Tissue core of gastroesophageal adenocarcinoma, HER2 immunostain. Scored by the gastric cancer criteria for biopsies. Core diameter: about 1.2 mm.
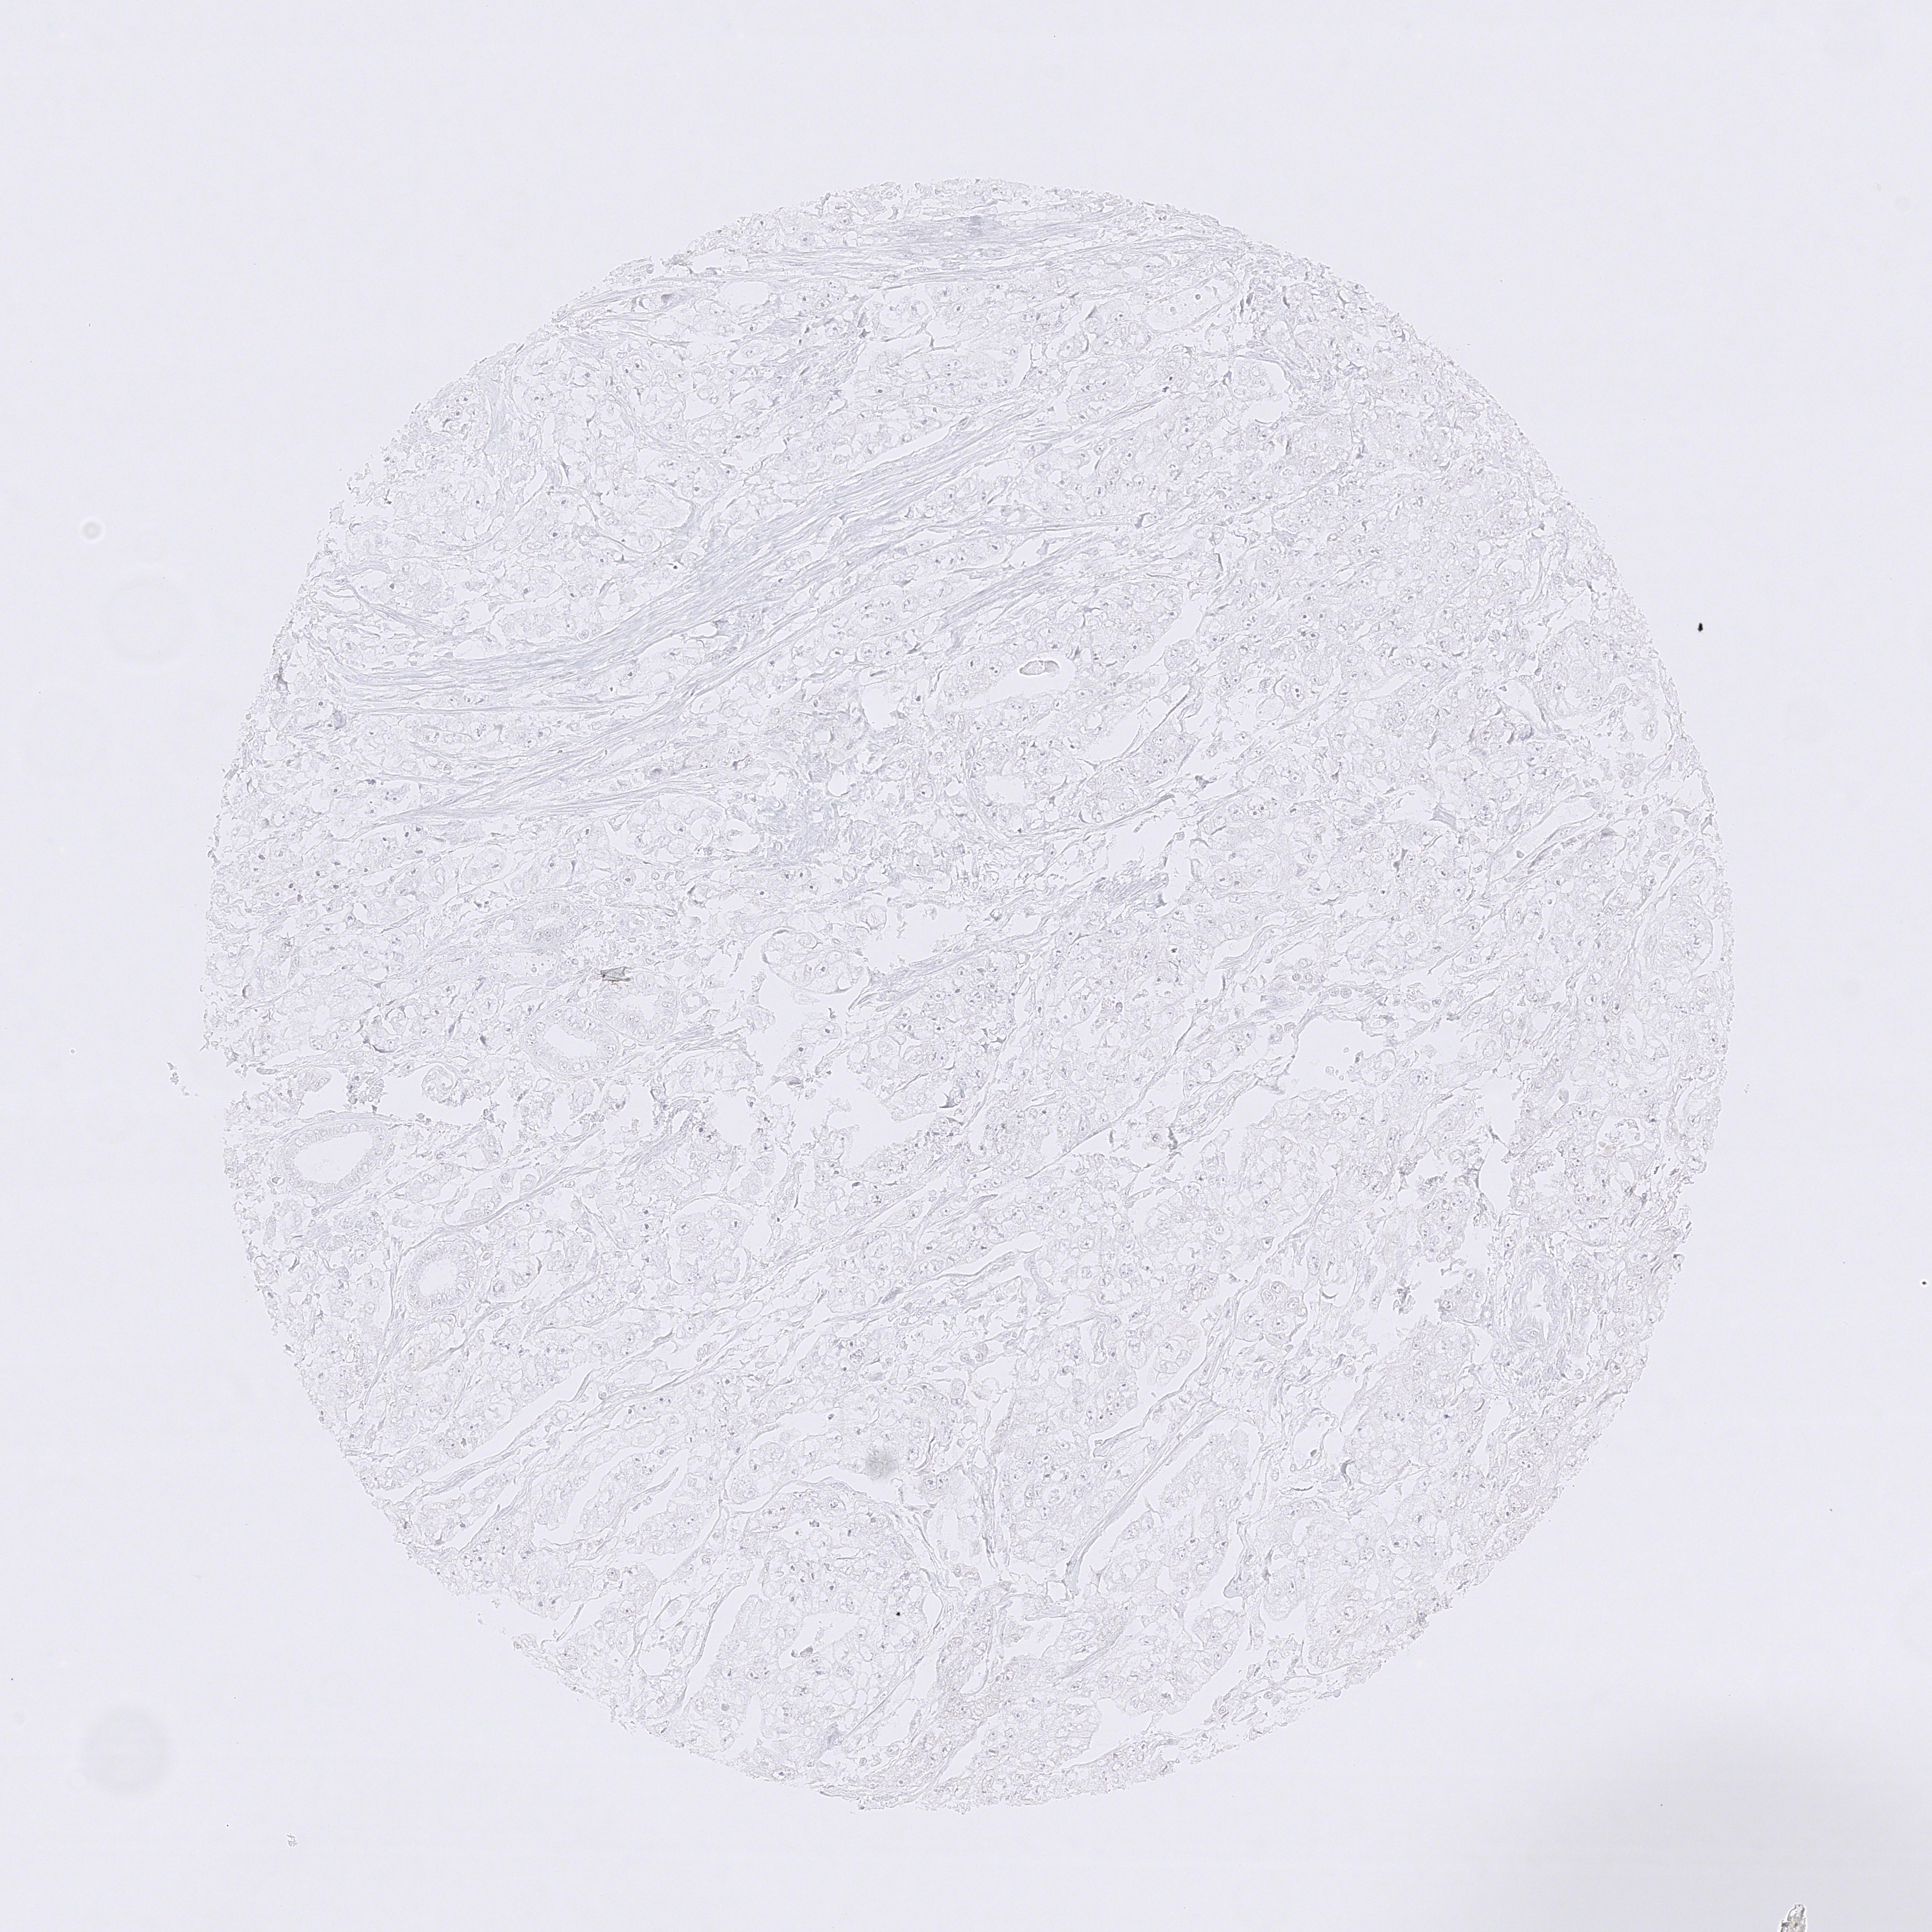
Negative for HER2 by immunohistochemistry (score 0).